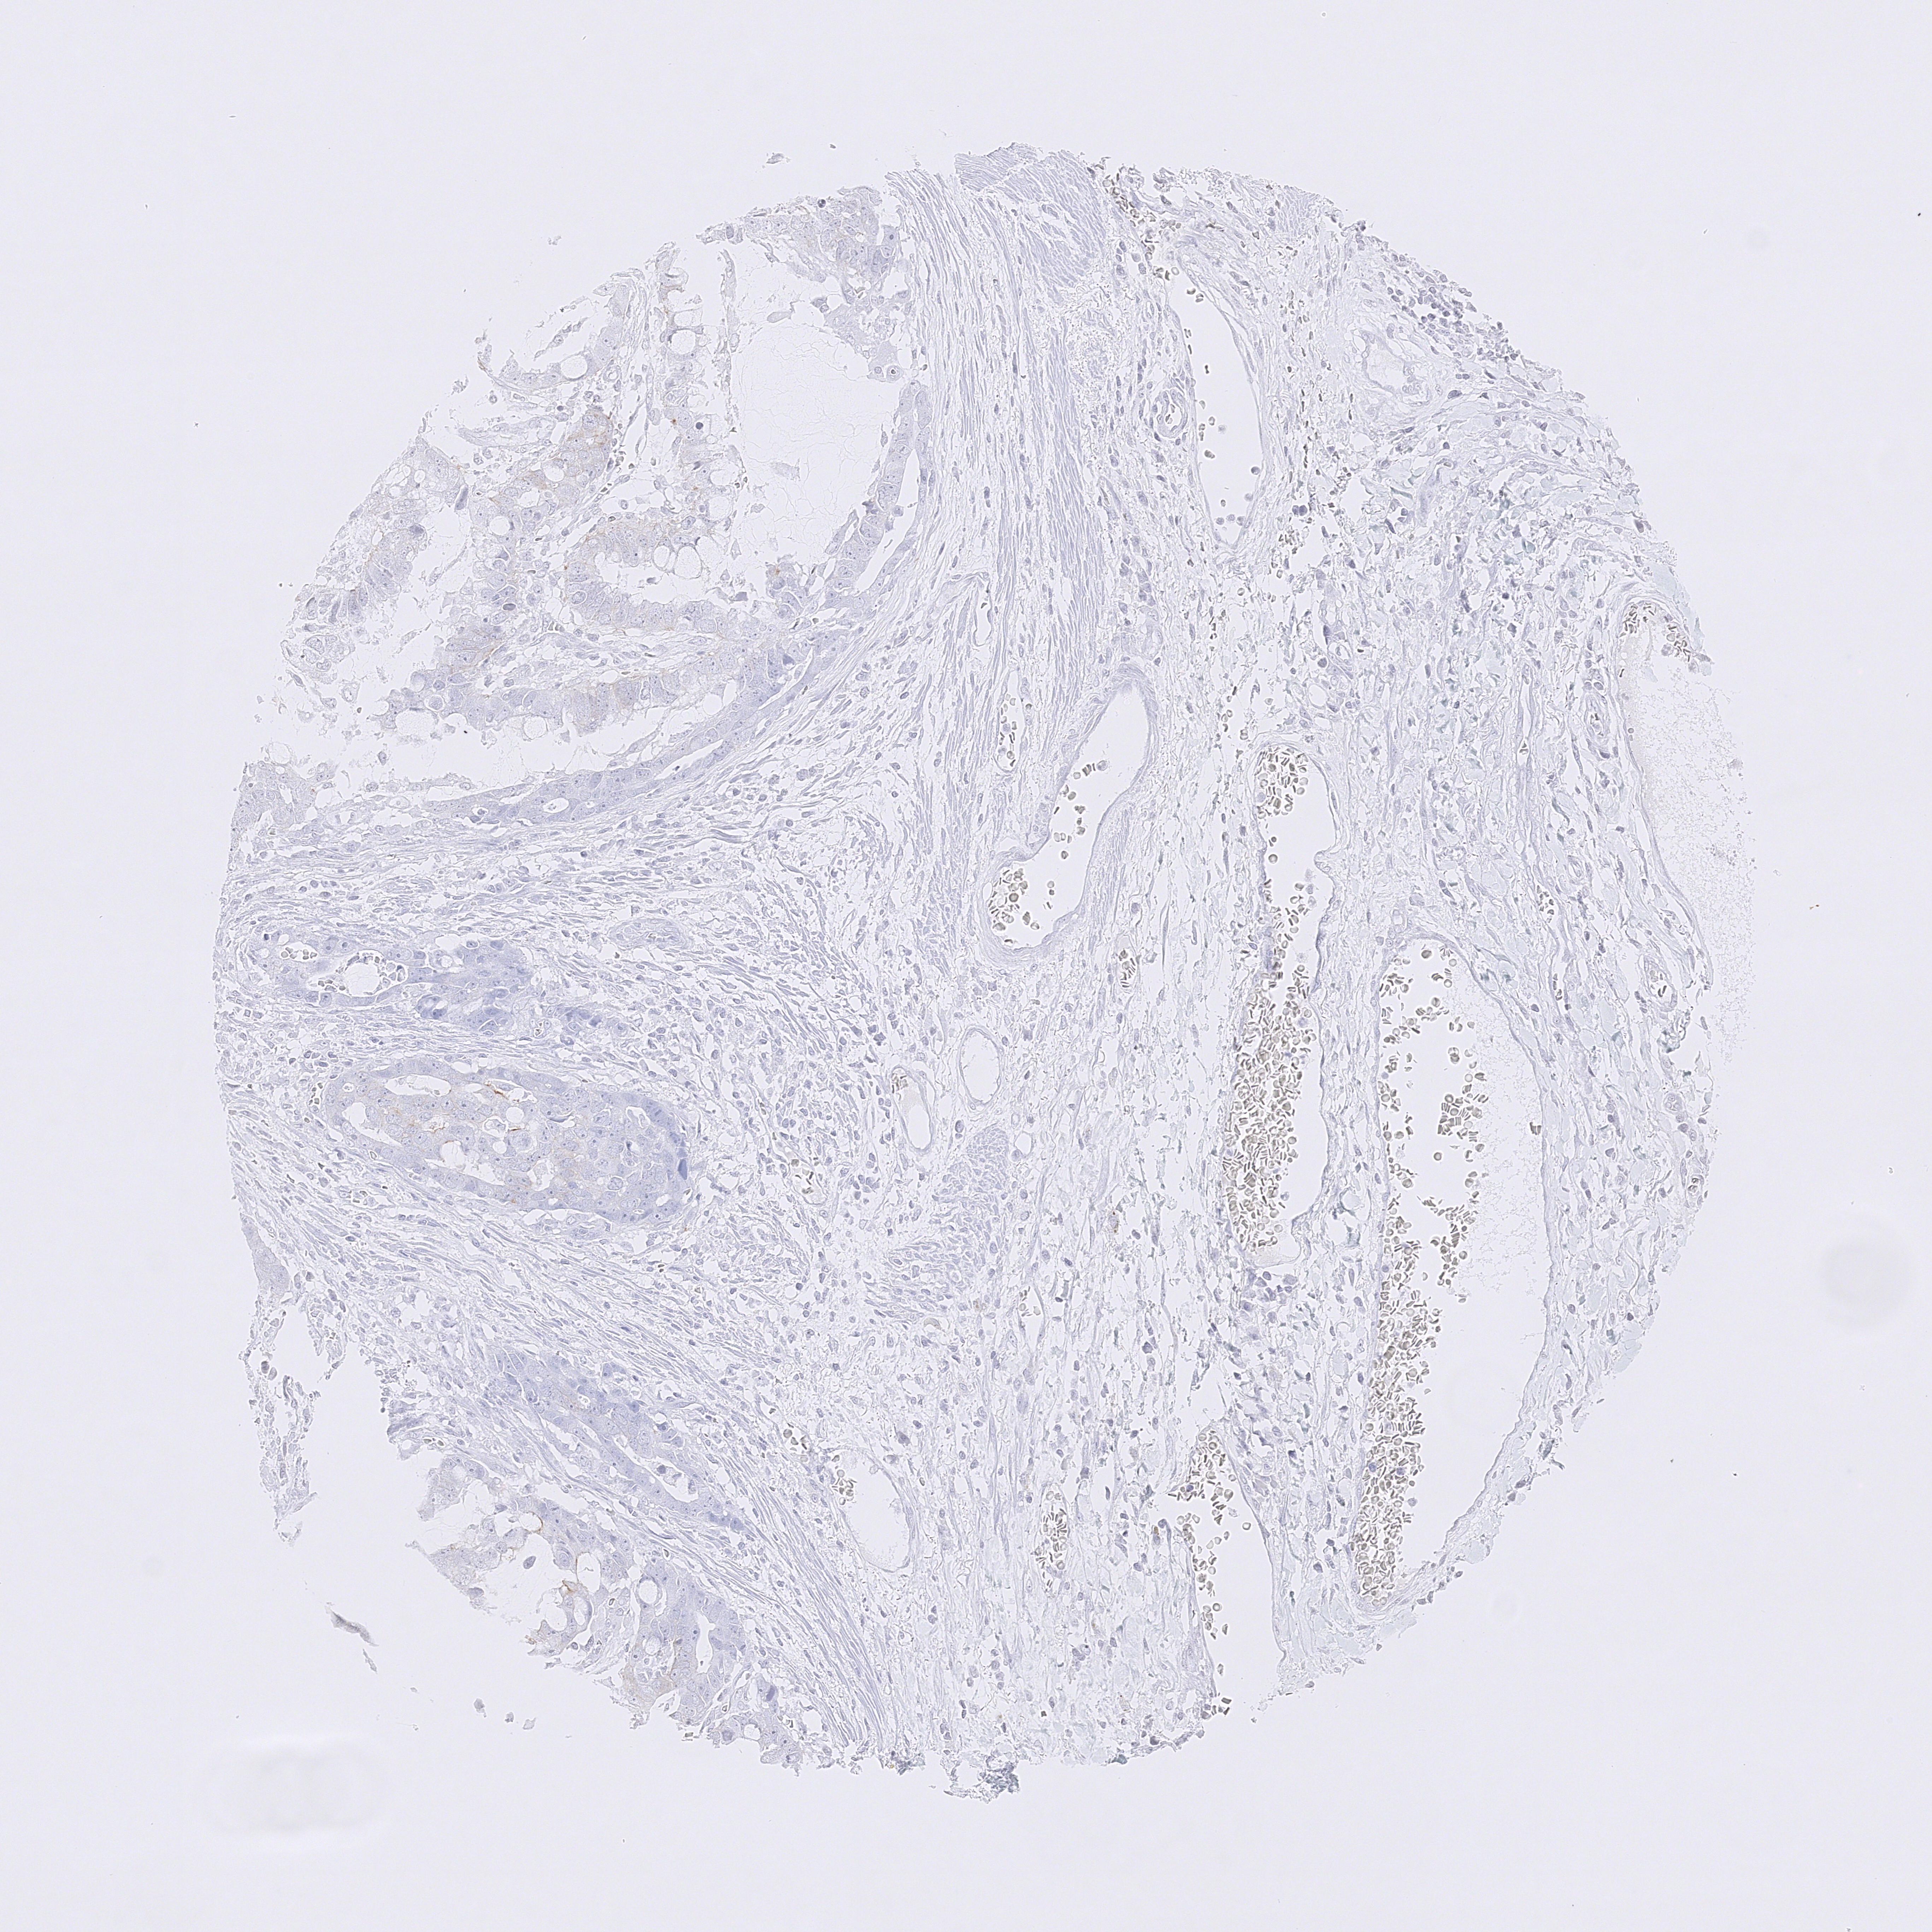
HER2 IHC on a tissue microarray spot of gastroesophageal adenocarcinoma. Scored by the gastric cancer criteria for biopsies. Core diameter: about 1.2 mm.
HER2 score: 0
Interpretation: negative